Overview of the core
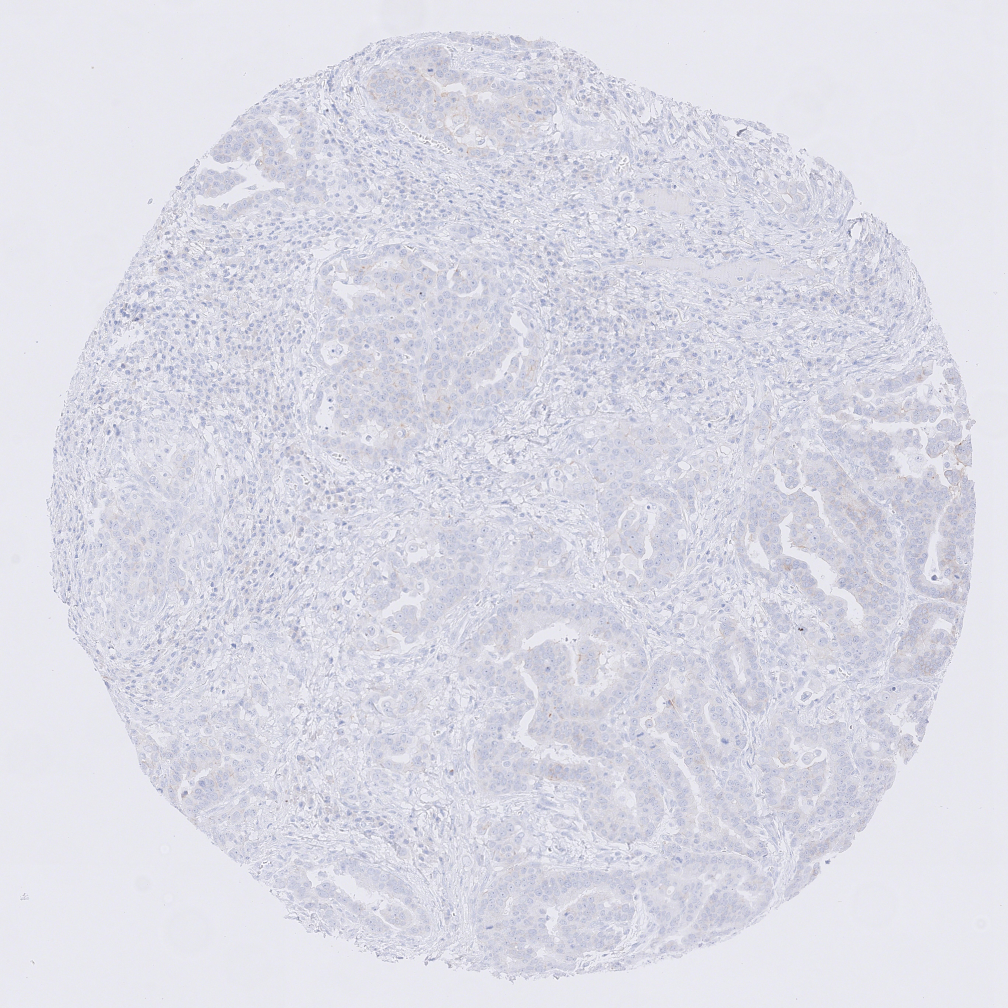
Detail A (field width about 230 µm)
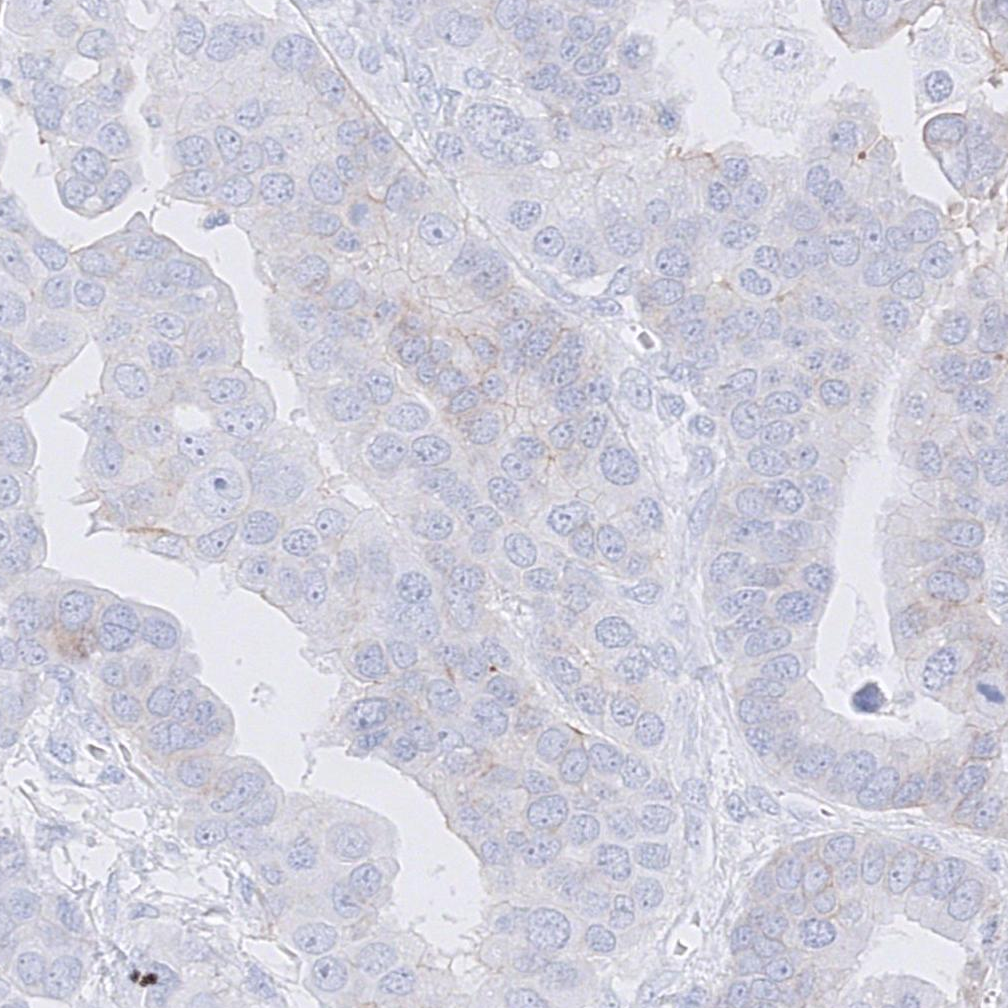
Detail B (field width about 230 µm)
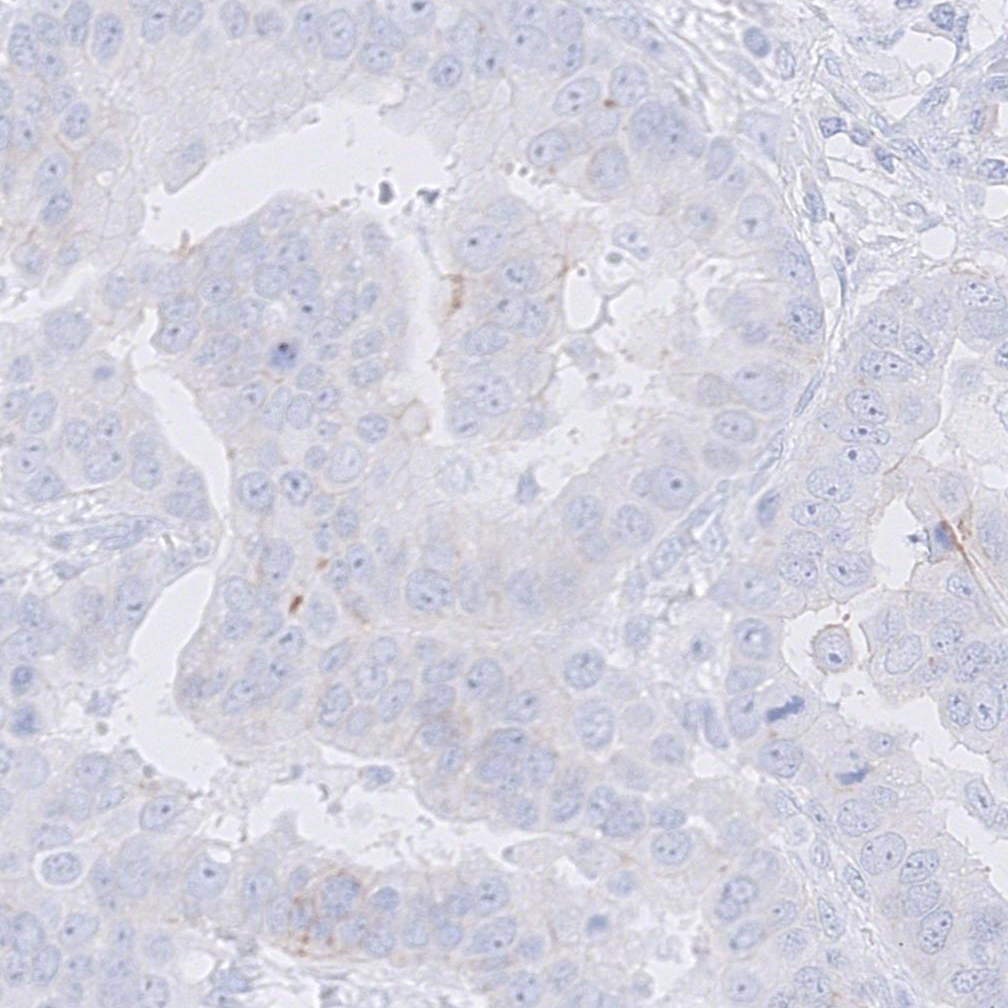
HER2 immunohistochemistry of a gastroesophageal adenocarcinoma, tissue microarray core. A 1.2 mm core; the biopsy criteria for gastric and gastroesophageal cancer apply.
HER2 status: negative